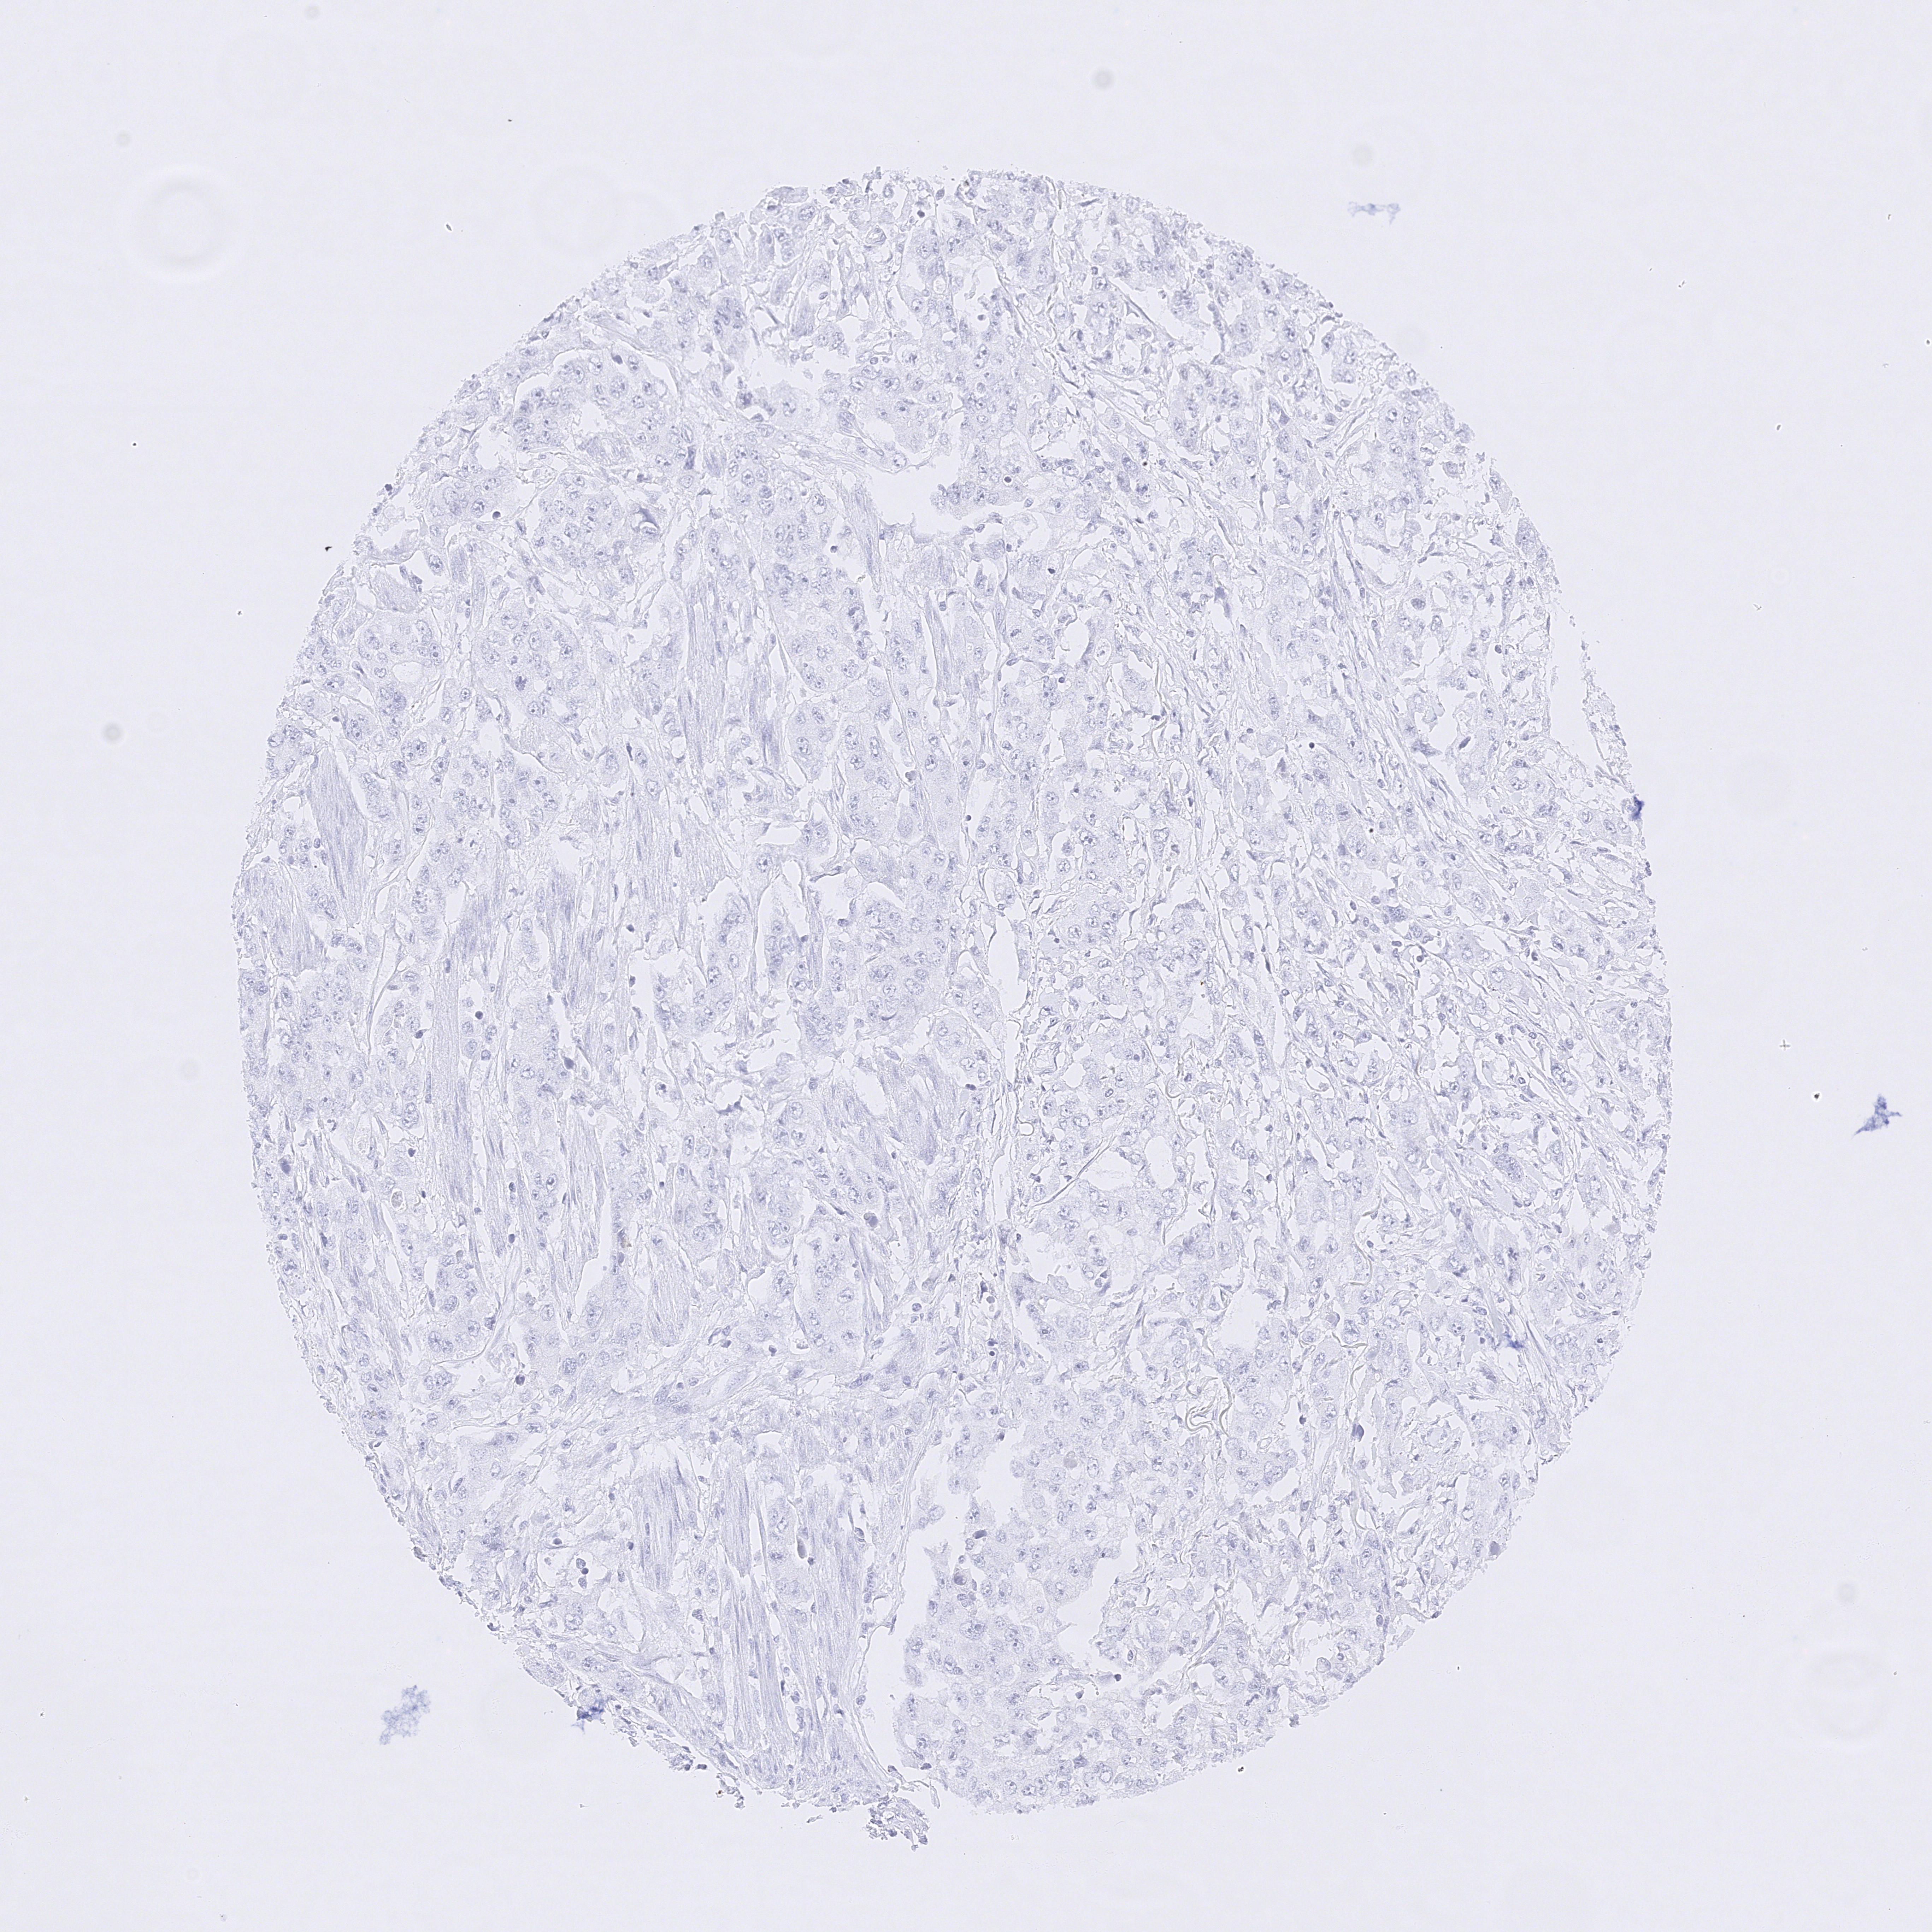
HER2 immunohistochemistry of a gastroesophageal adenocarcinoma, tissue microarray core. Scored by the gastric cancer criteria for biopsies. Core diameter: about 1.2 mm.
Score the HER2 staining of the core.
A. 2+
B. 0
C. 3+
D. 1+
B. 0